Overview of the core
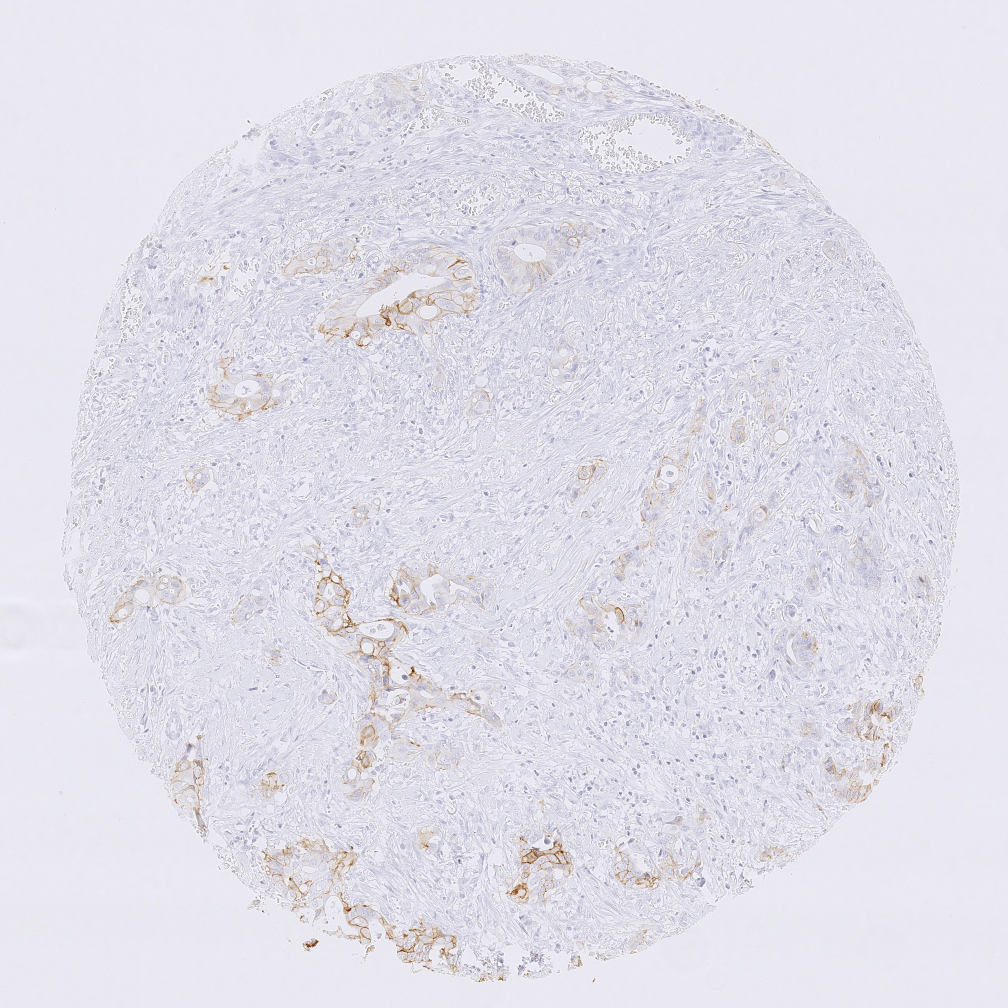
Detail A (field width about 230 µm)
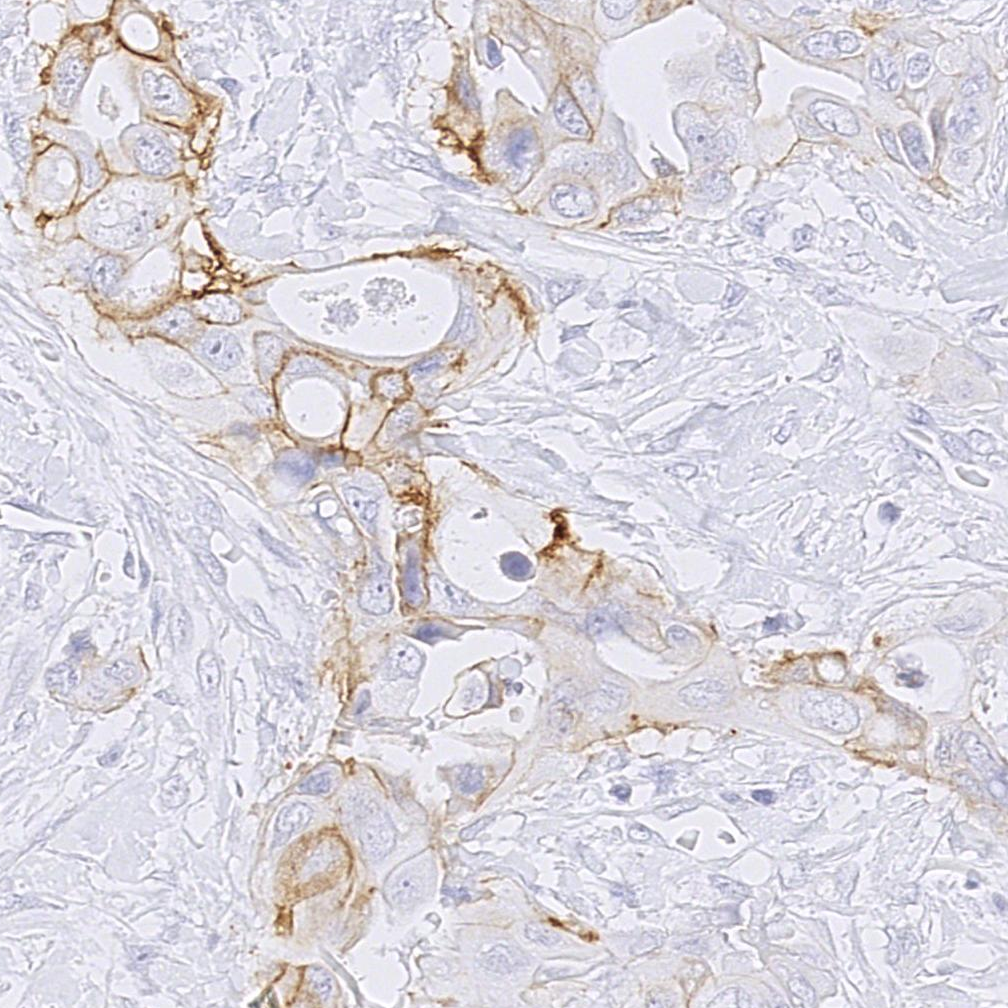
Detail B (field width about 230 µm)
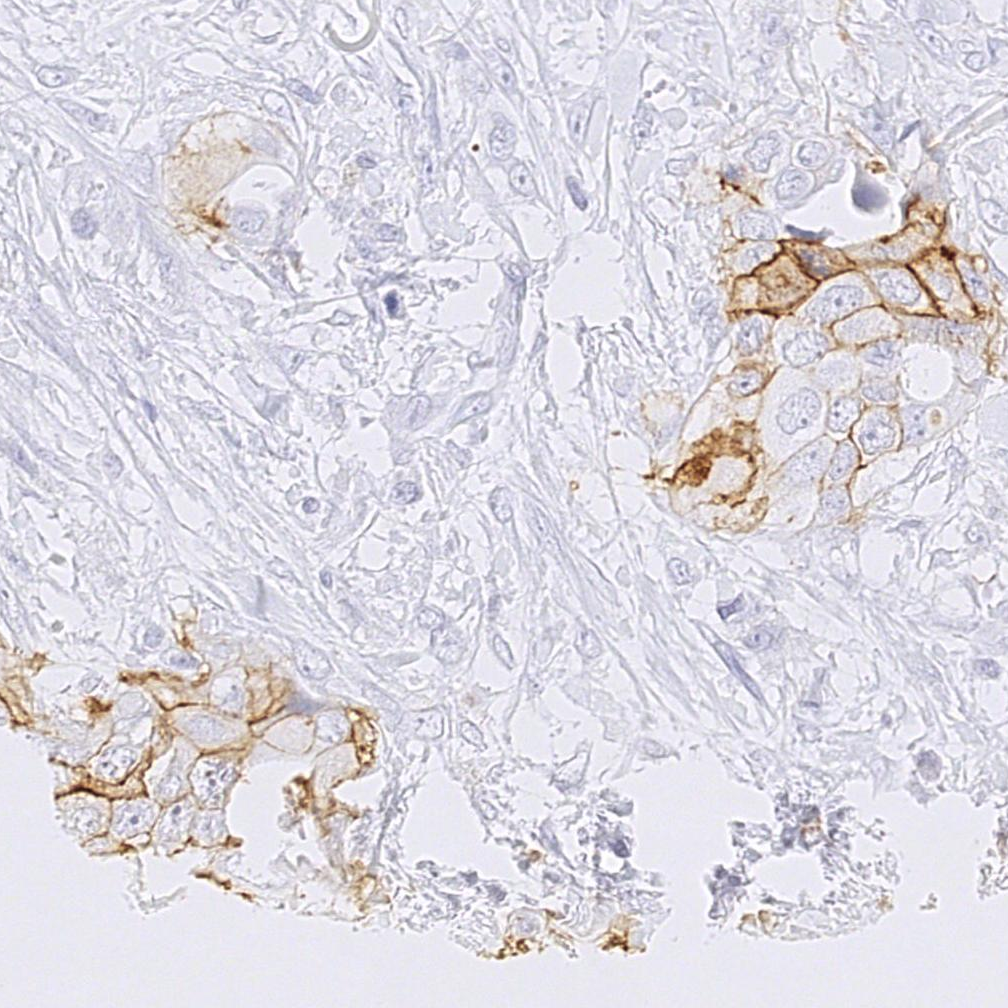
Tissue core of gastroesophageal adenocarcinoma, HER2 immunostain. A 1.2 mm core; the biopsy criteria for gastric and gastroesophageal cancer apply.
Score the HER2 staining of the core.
IHC score: 2+, equivocal. This score means a cluster of 5 or more tumor cells with weak to moderate membrane staining, complete, basolateral or lateral.
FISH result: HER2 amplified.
The final HER2 status is positive.